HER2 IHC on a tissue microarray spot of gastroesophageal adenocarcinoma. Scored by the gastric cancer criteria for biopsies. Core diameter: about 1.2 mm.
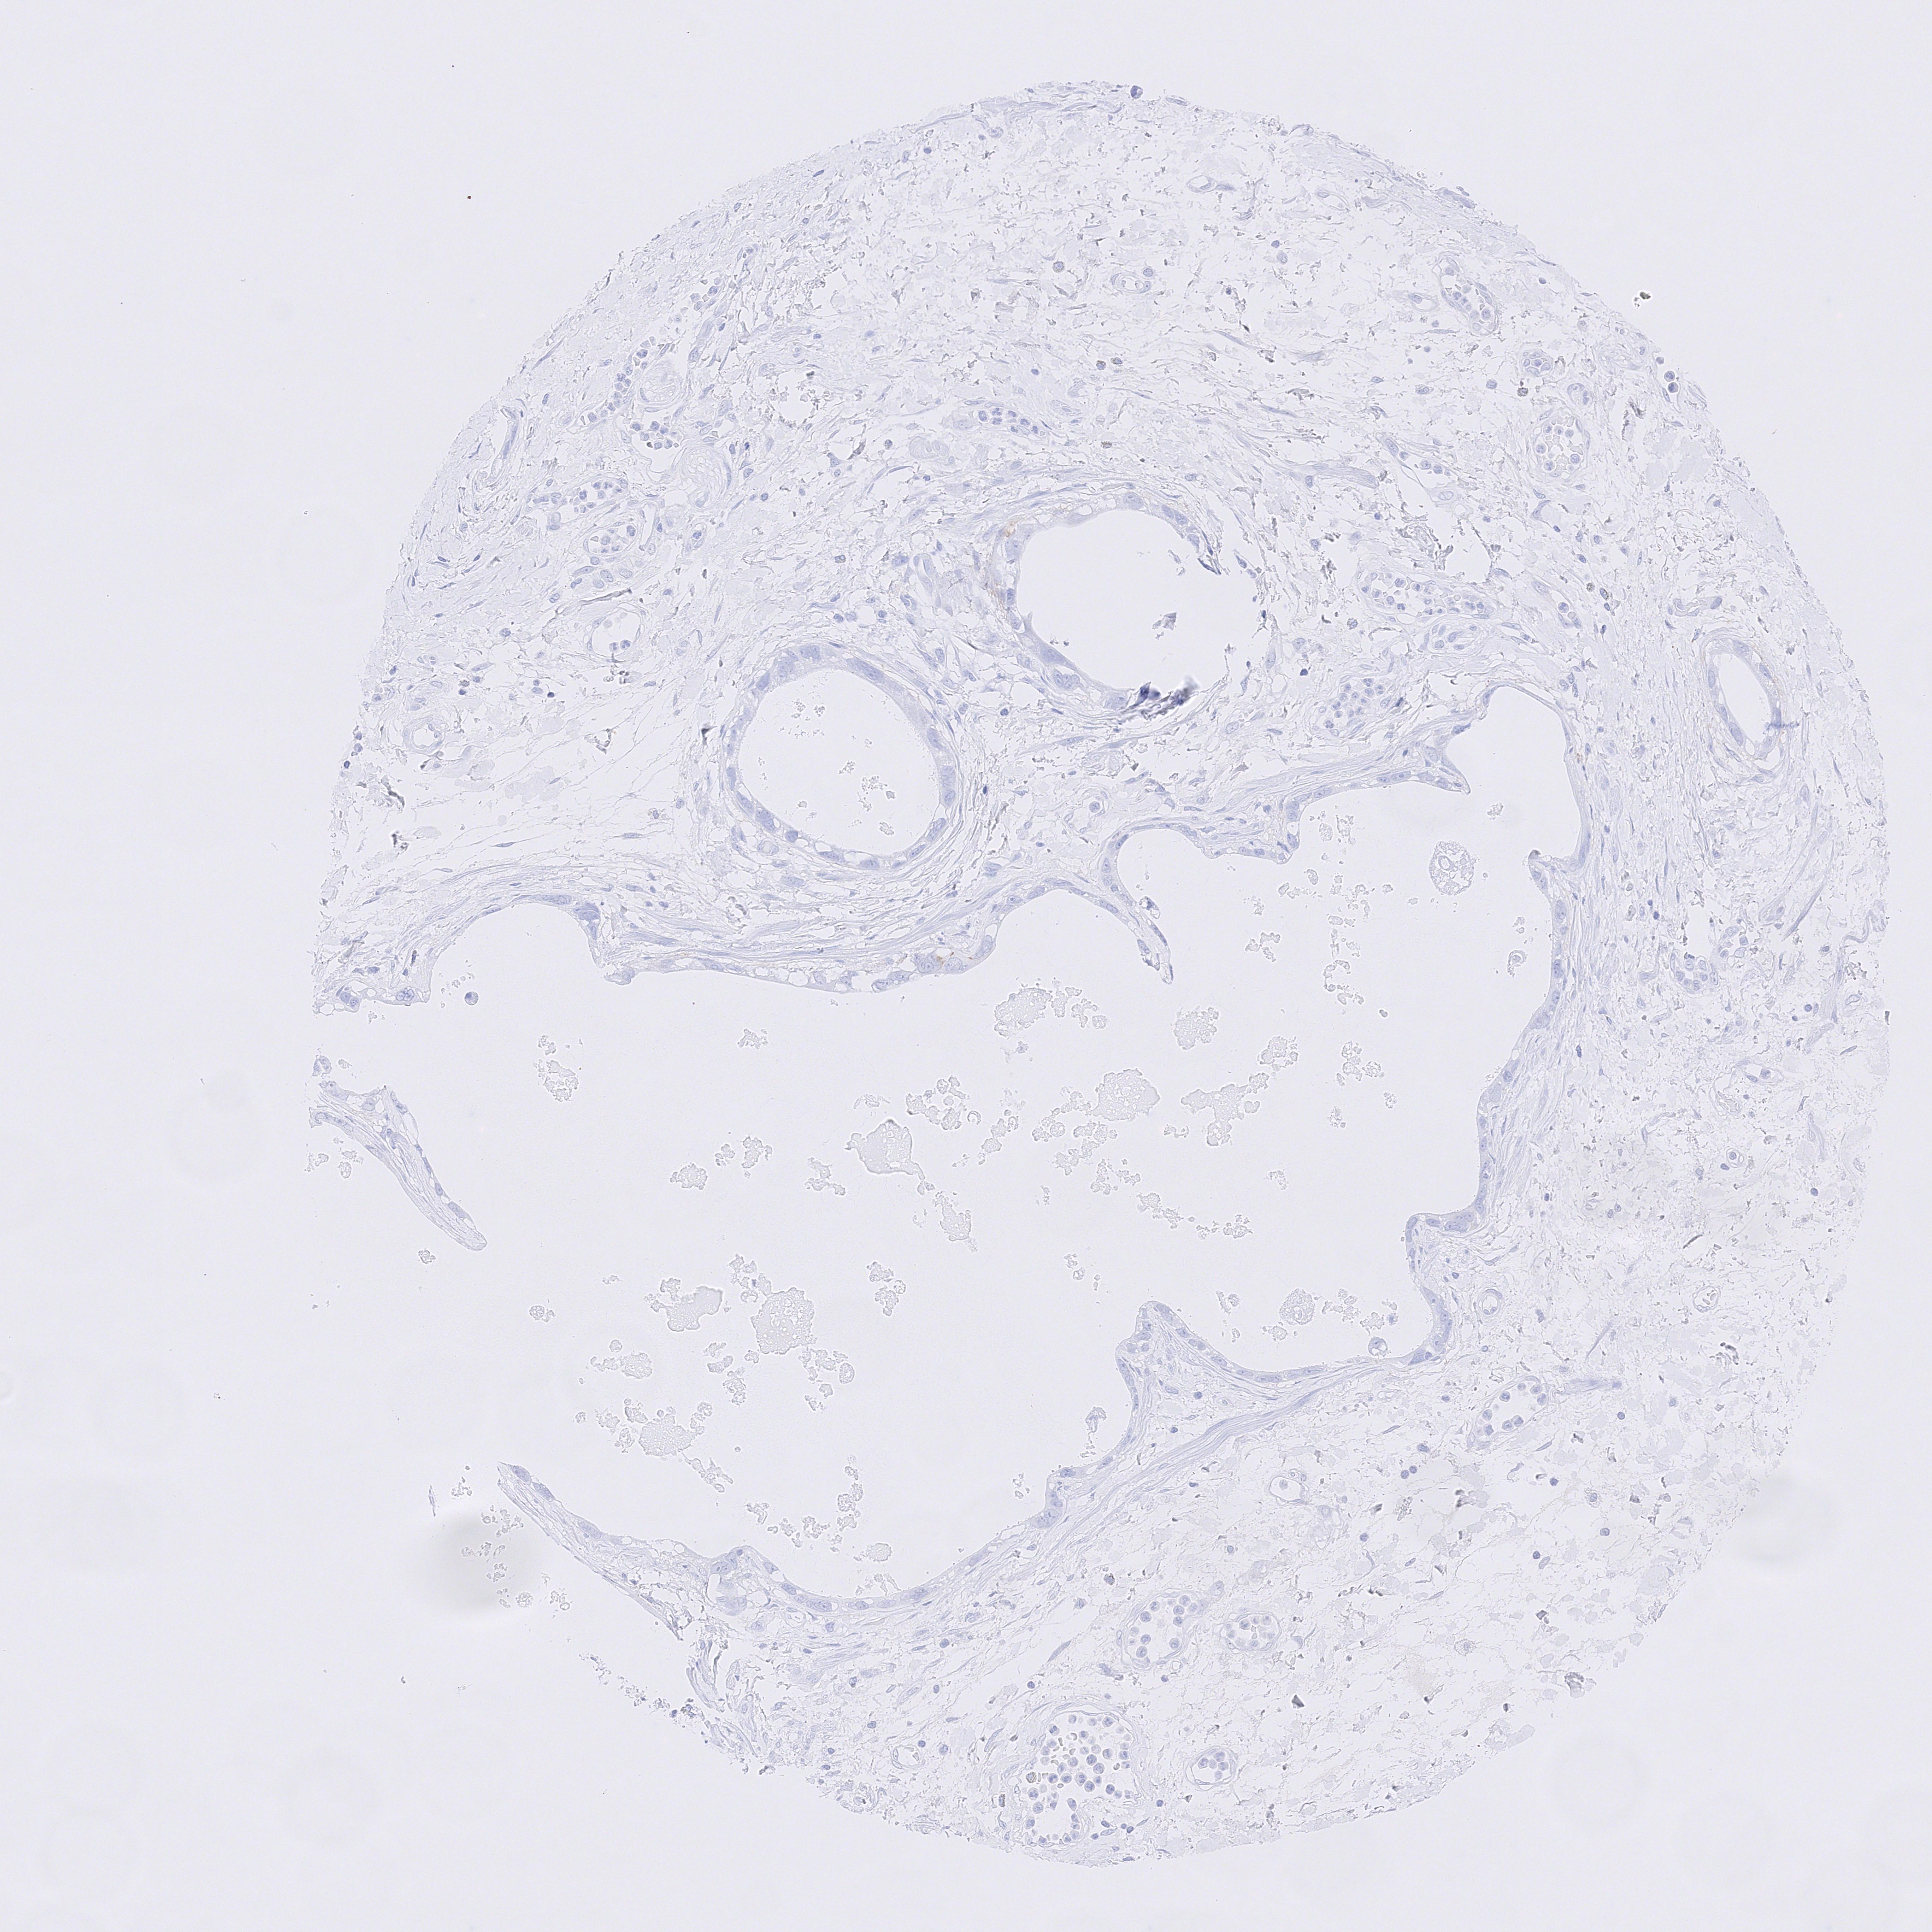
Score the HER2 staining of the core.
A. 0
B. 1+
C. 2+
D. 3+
A. 0